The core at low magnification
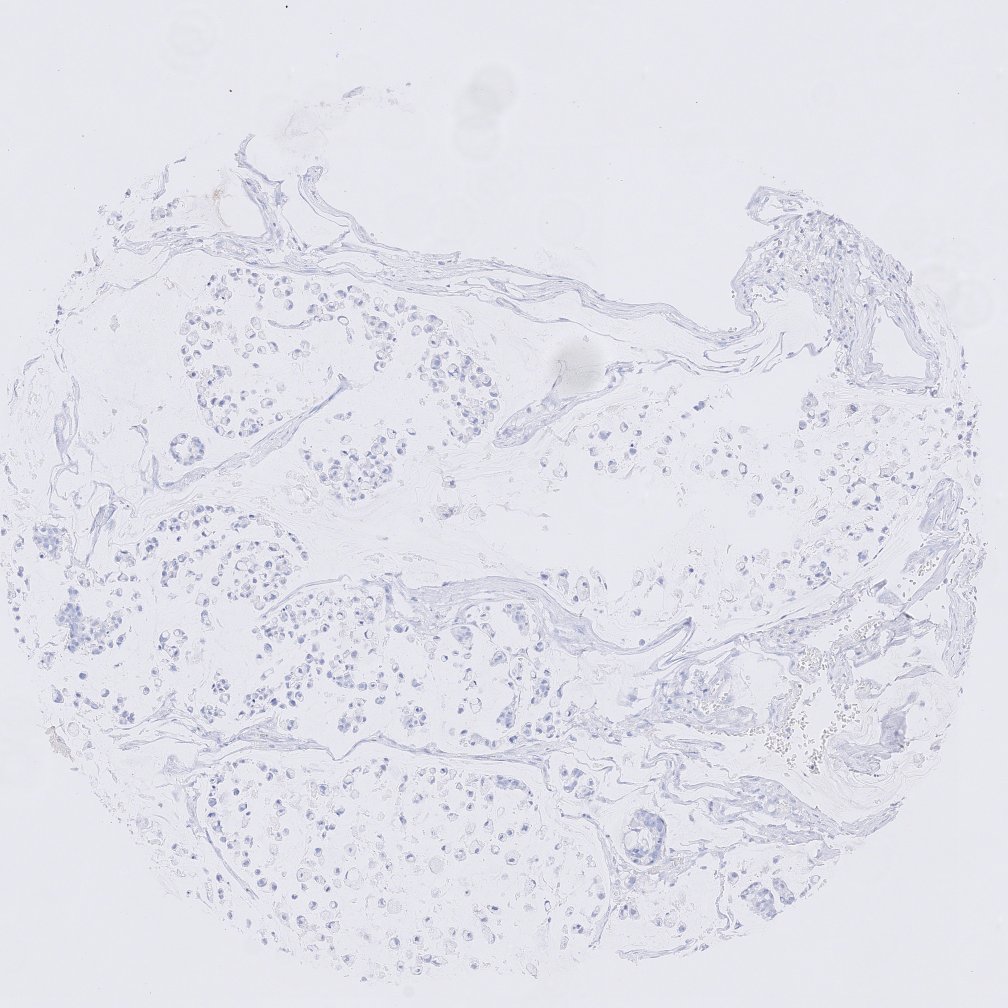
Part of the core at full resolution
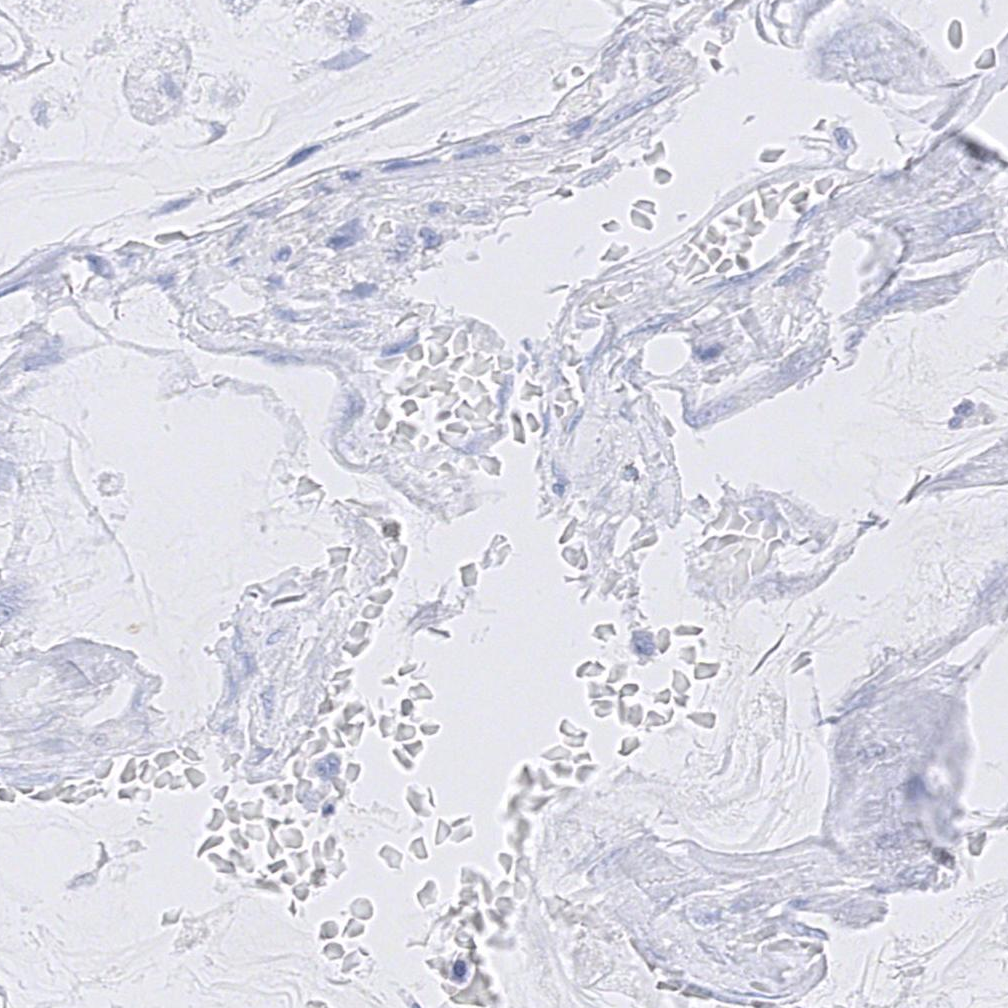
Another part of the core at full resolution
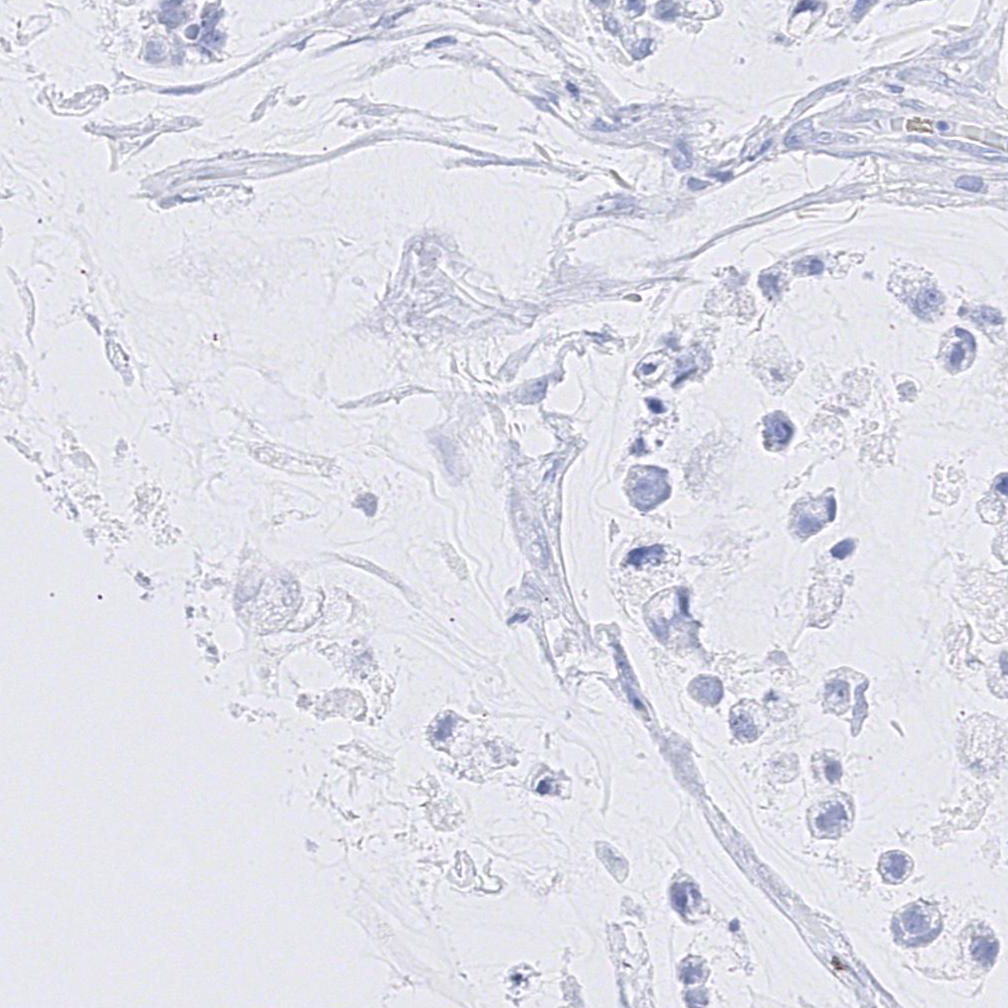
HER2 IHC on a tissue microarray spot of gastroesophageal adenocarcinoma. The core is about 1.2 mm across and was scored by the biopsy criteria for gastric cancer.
HER2 status: negative